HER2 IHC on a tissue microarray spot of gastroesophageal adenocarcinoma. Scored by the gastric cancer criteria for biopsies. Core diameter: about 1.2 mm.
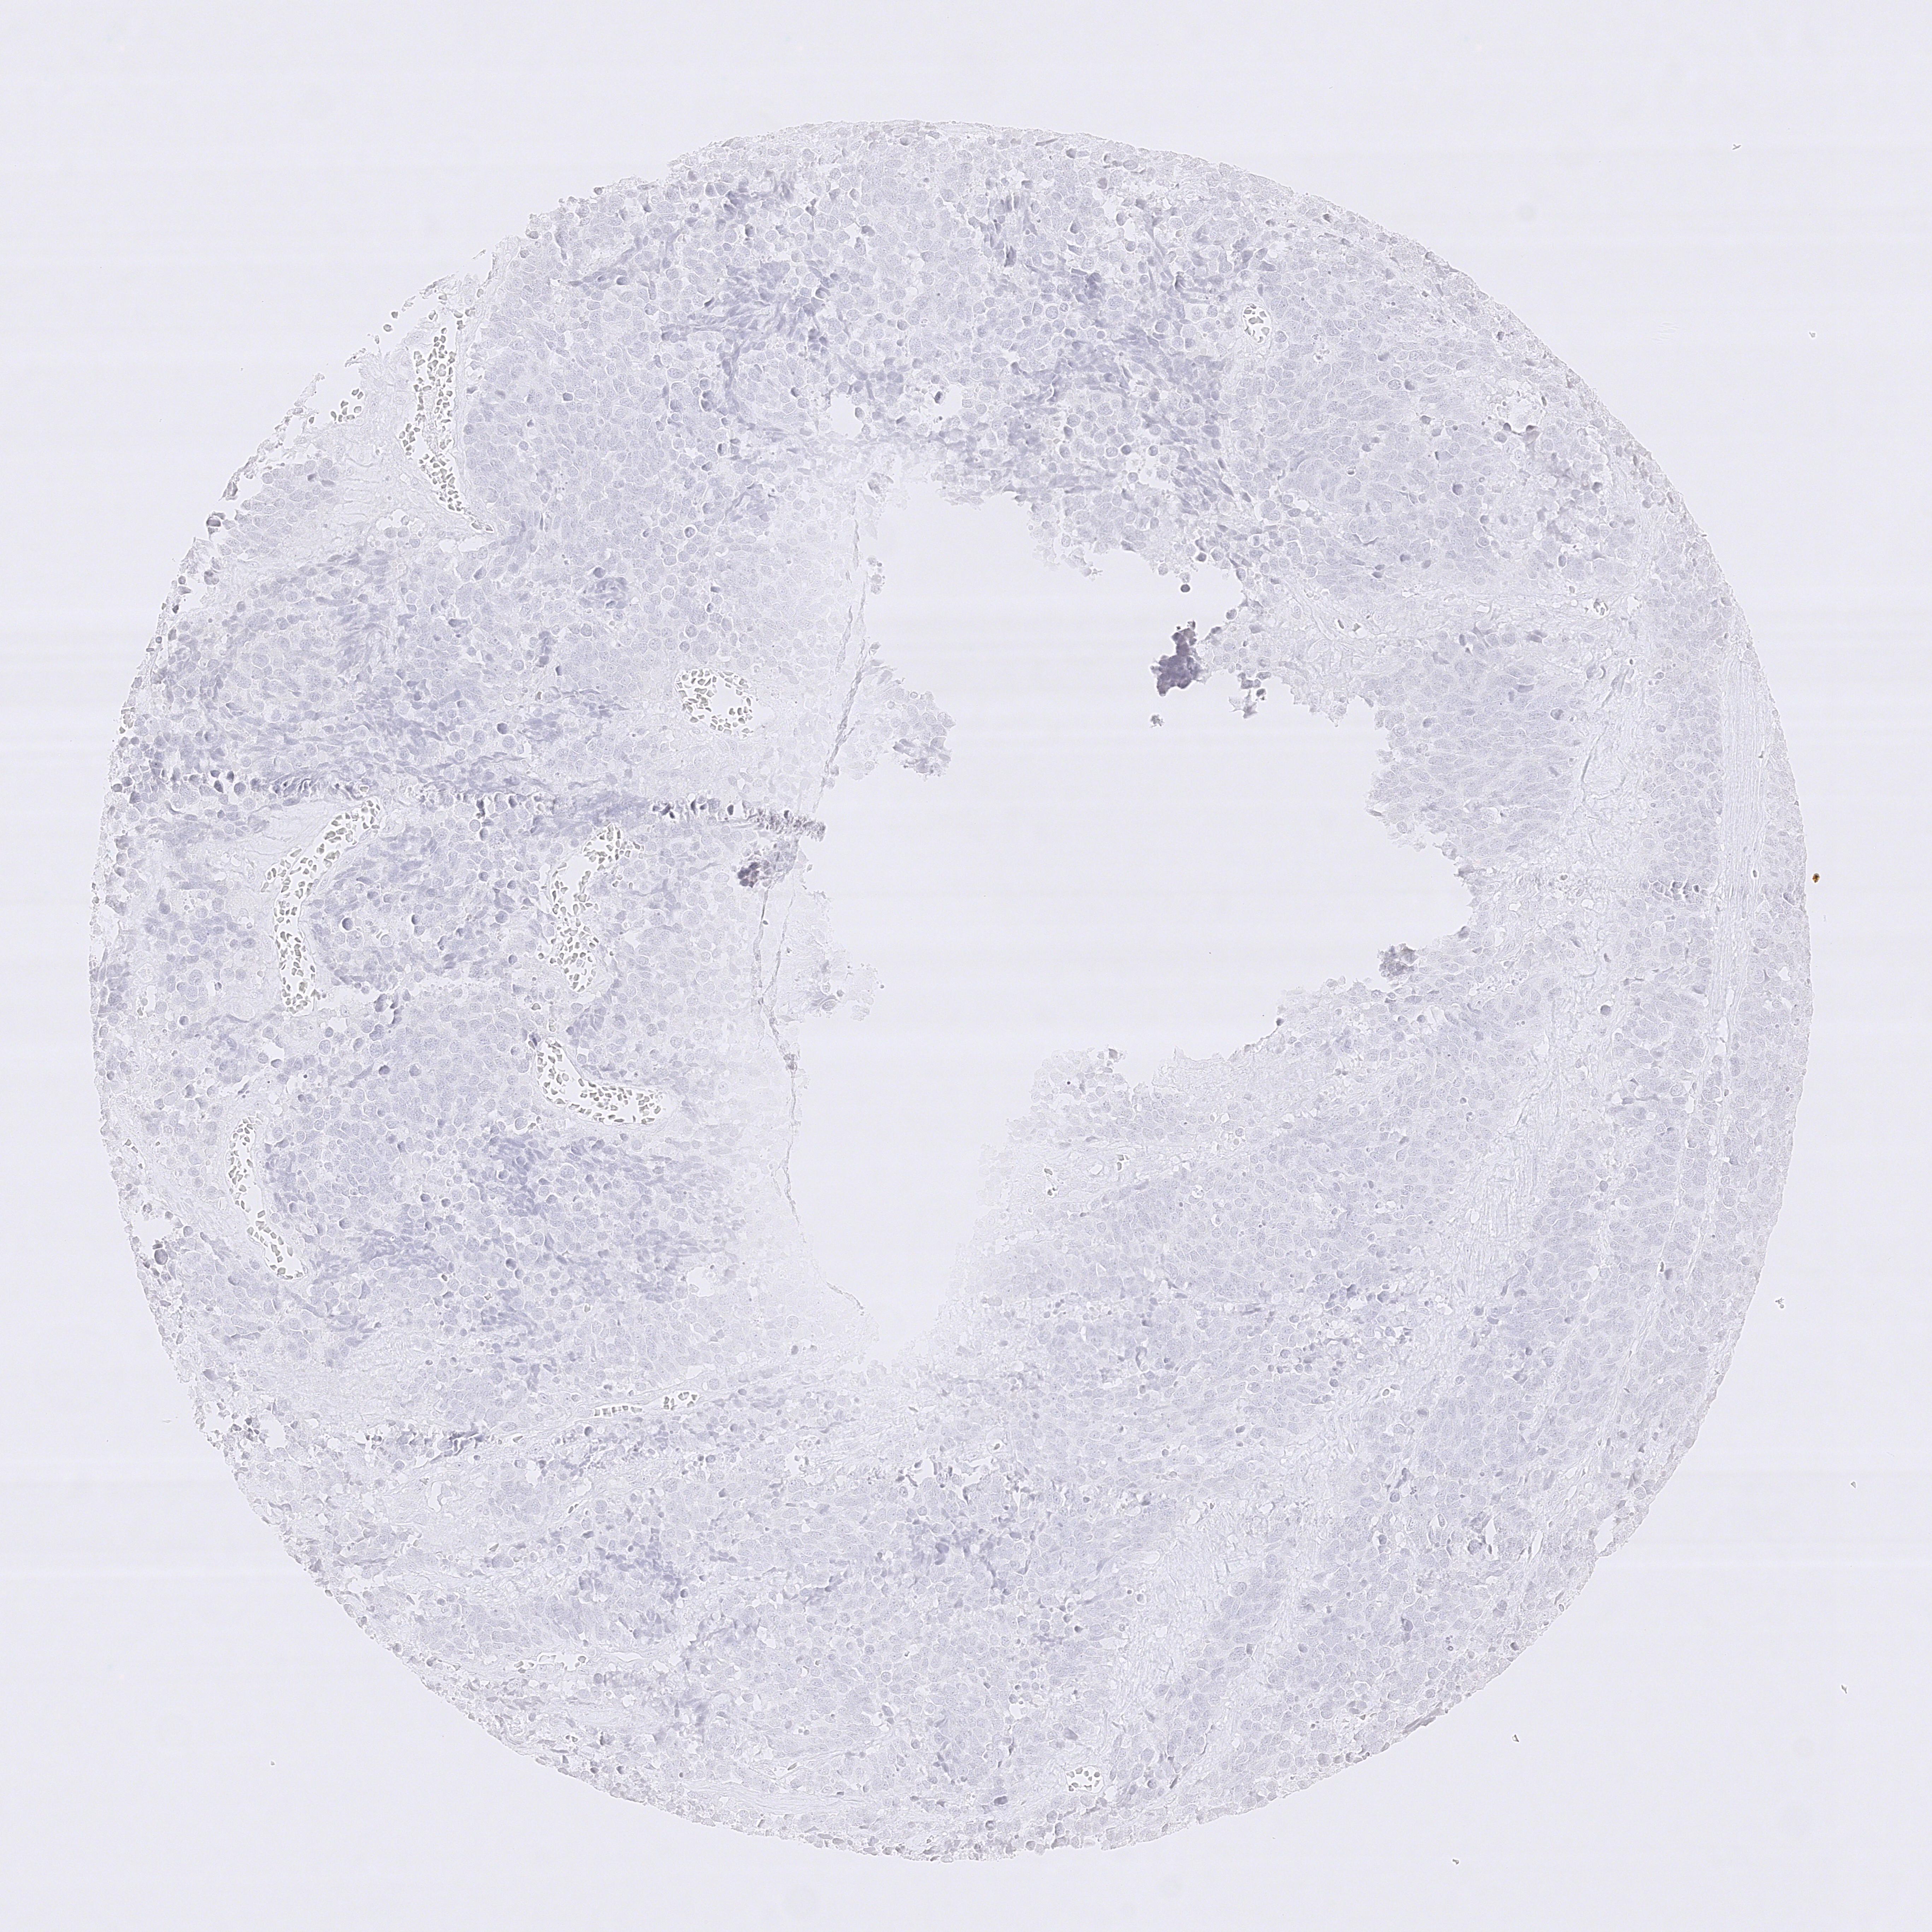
HER2 score: 0
Interpretation: negative